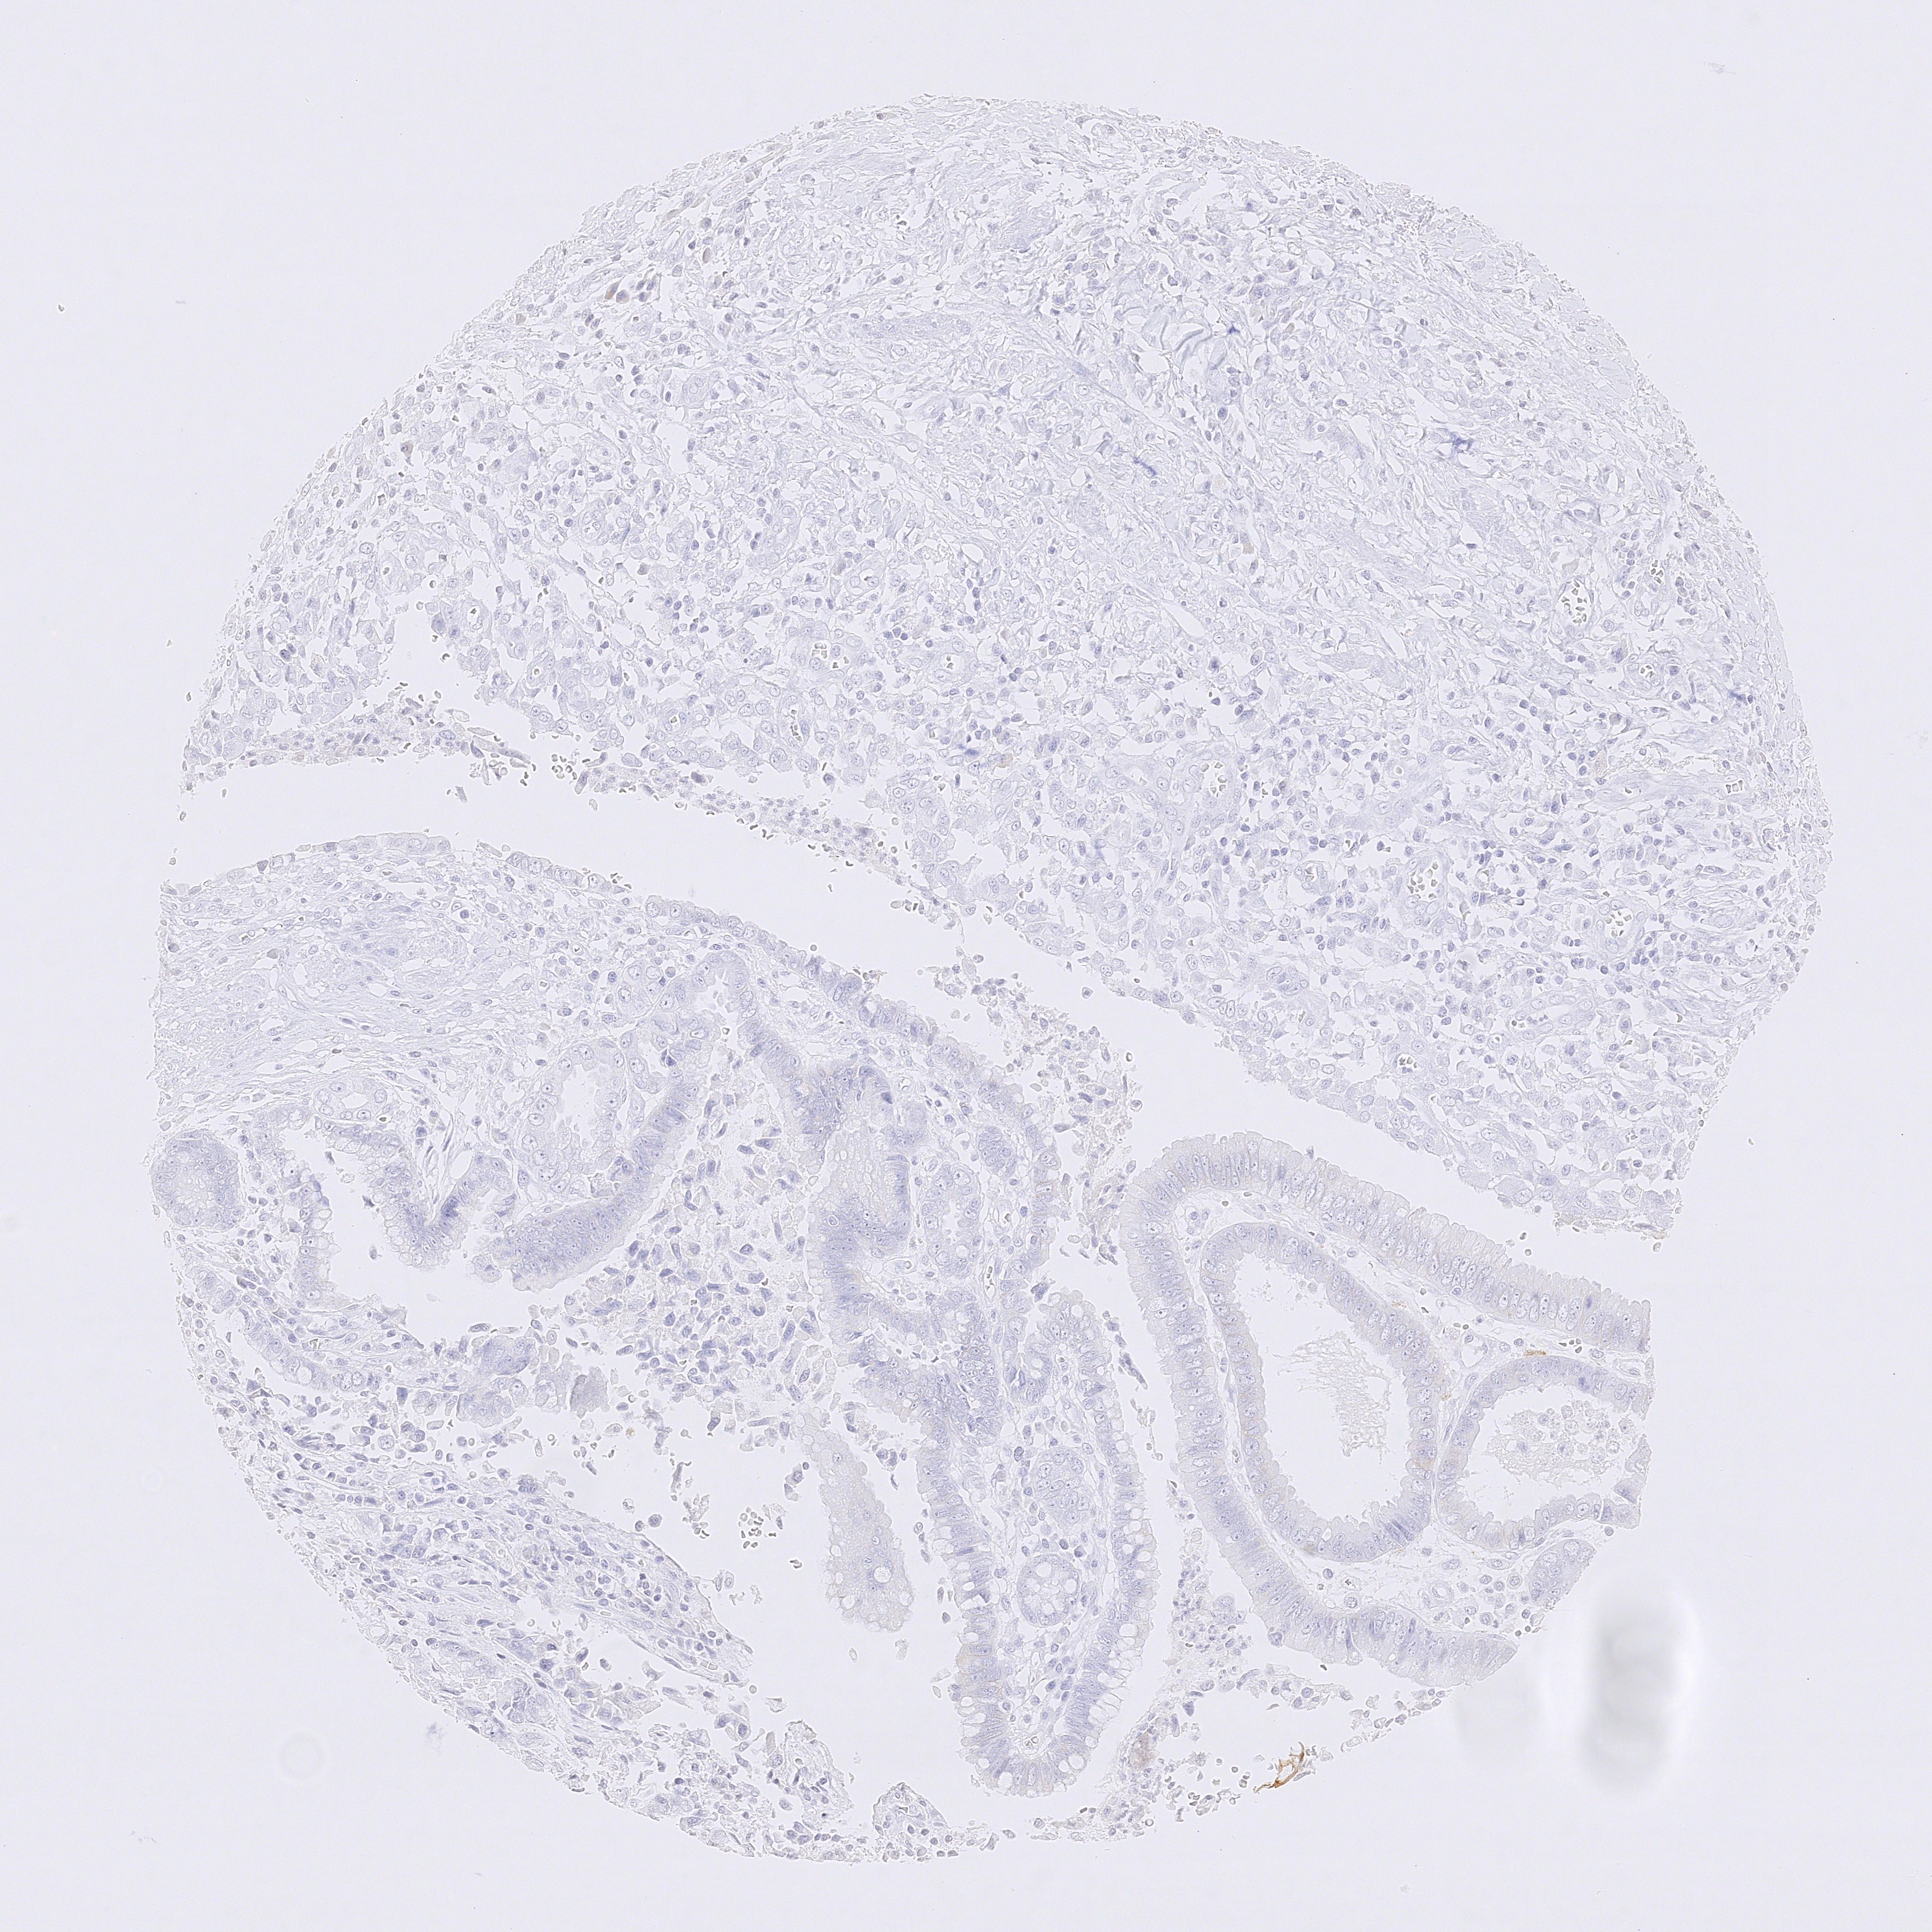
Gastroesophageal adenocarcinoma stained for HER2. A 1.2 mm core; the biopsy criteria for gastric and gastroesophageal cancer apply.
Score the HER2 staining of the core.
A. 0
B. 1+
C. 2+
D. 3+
A. 0